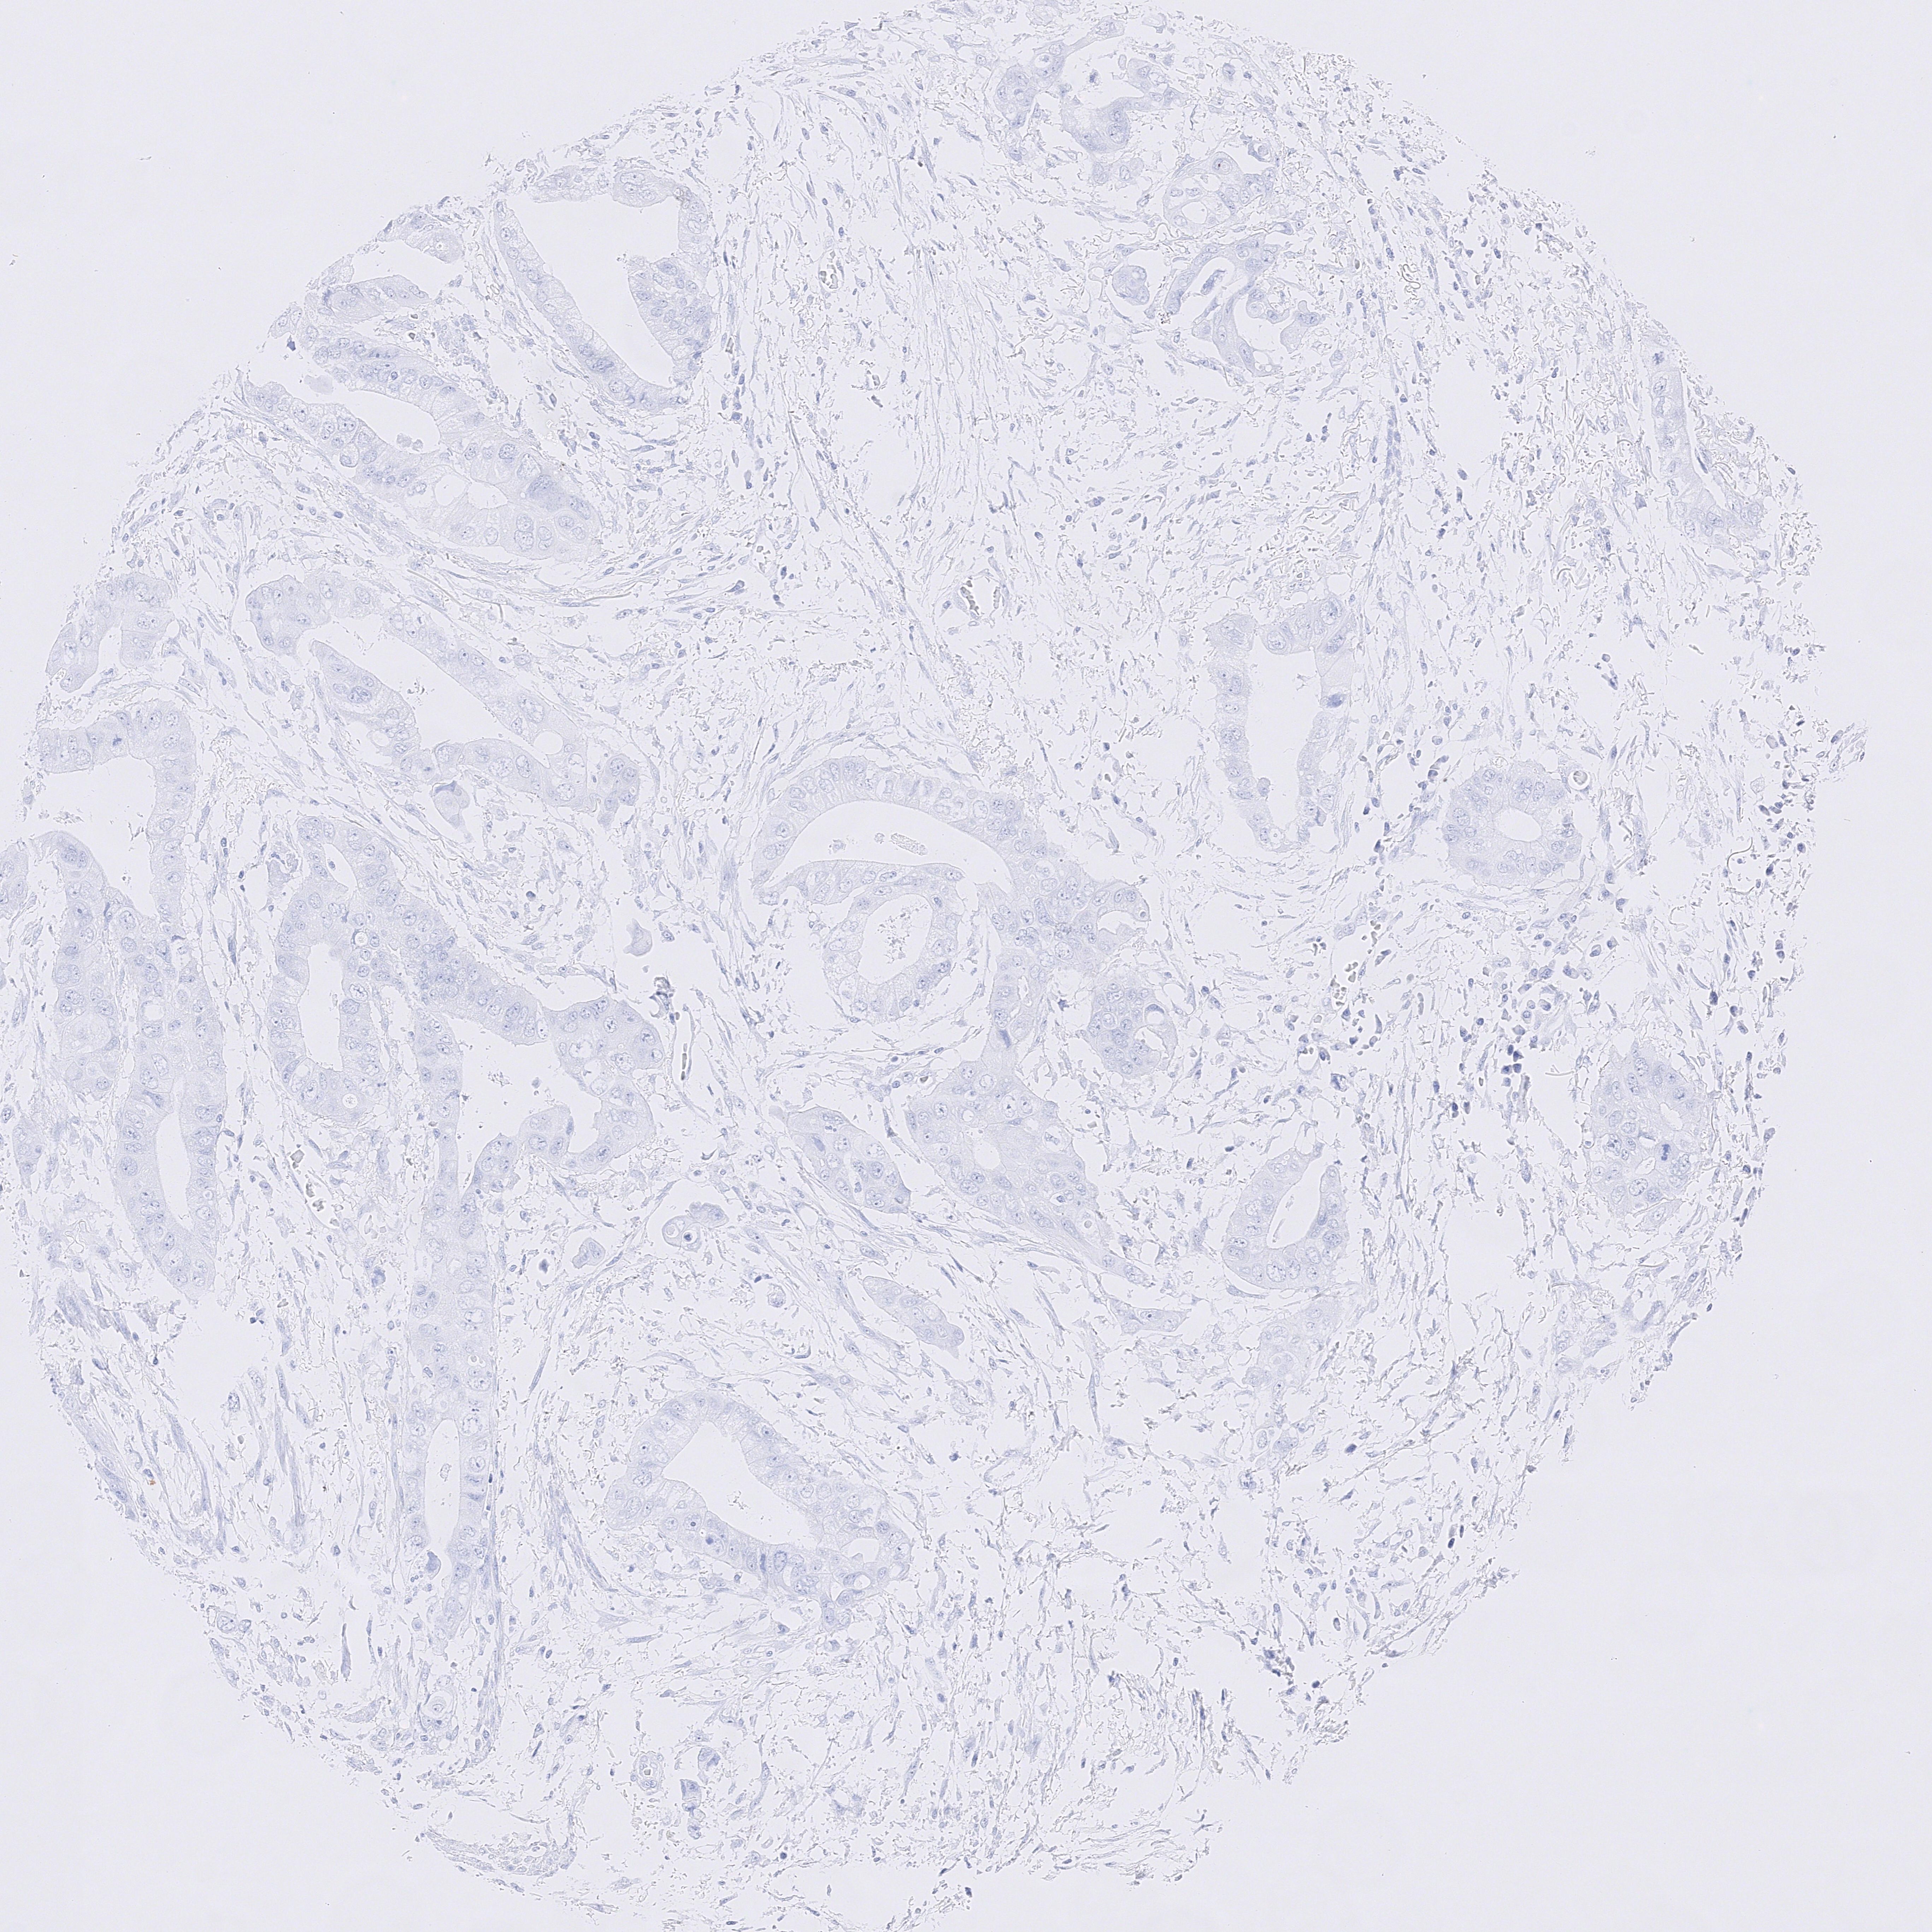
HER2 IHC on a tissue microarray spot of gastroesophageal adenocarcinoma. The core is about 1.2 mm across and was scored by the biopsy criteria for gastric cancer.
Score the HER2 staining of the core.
Score 0, which is negative.